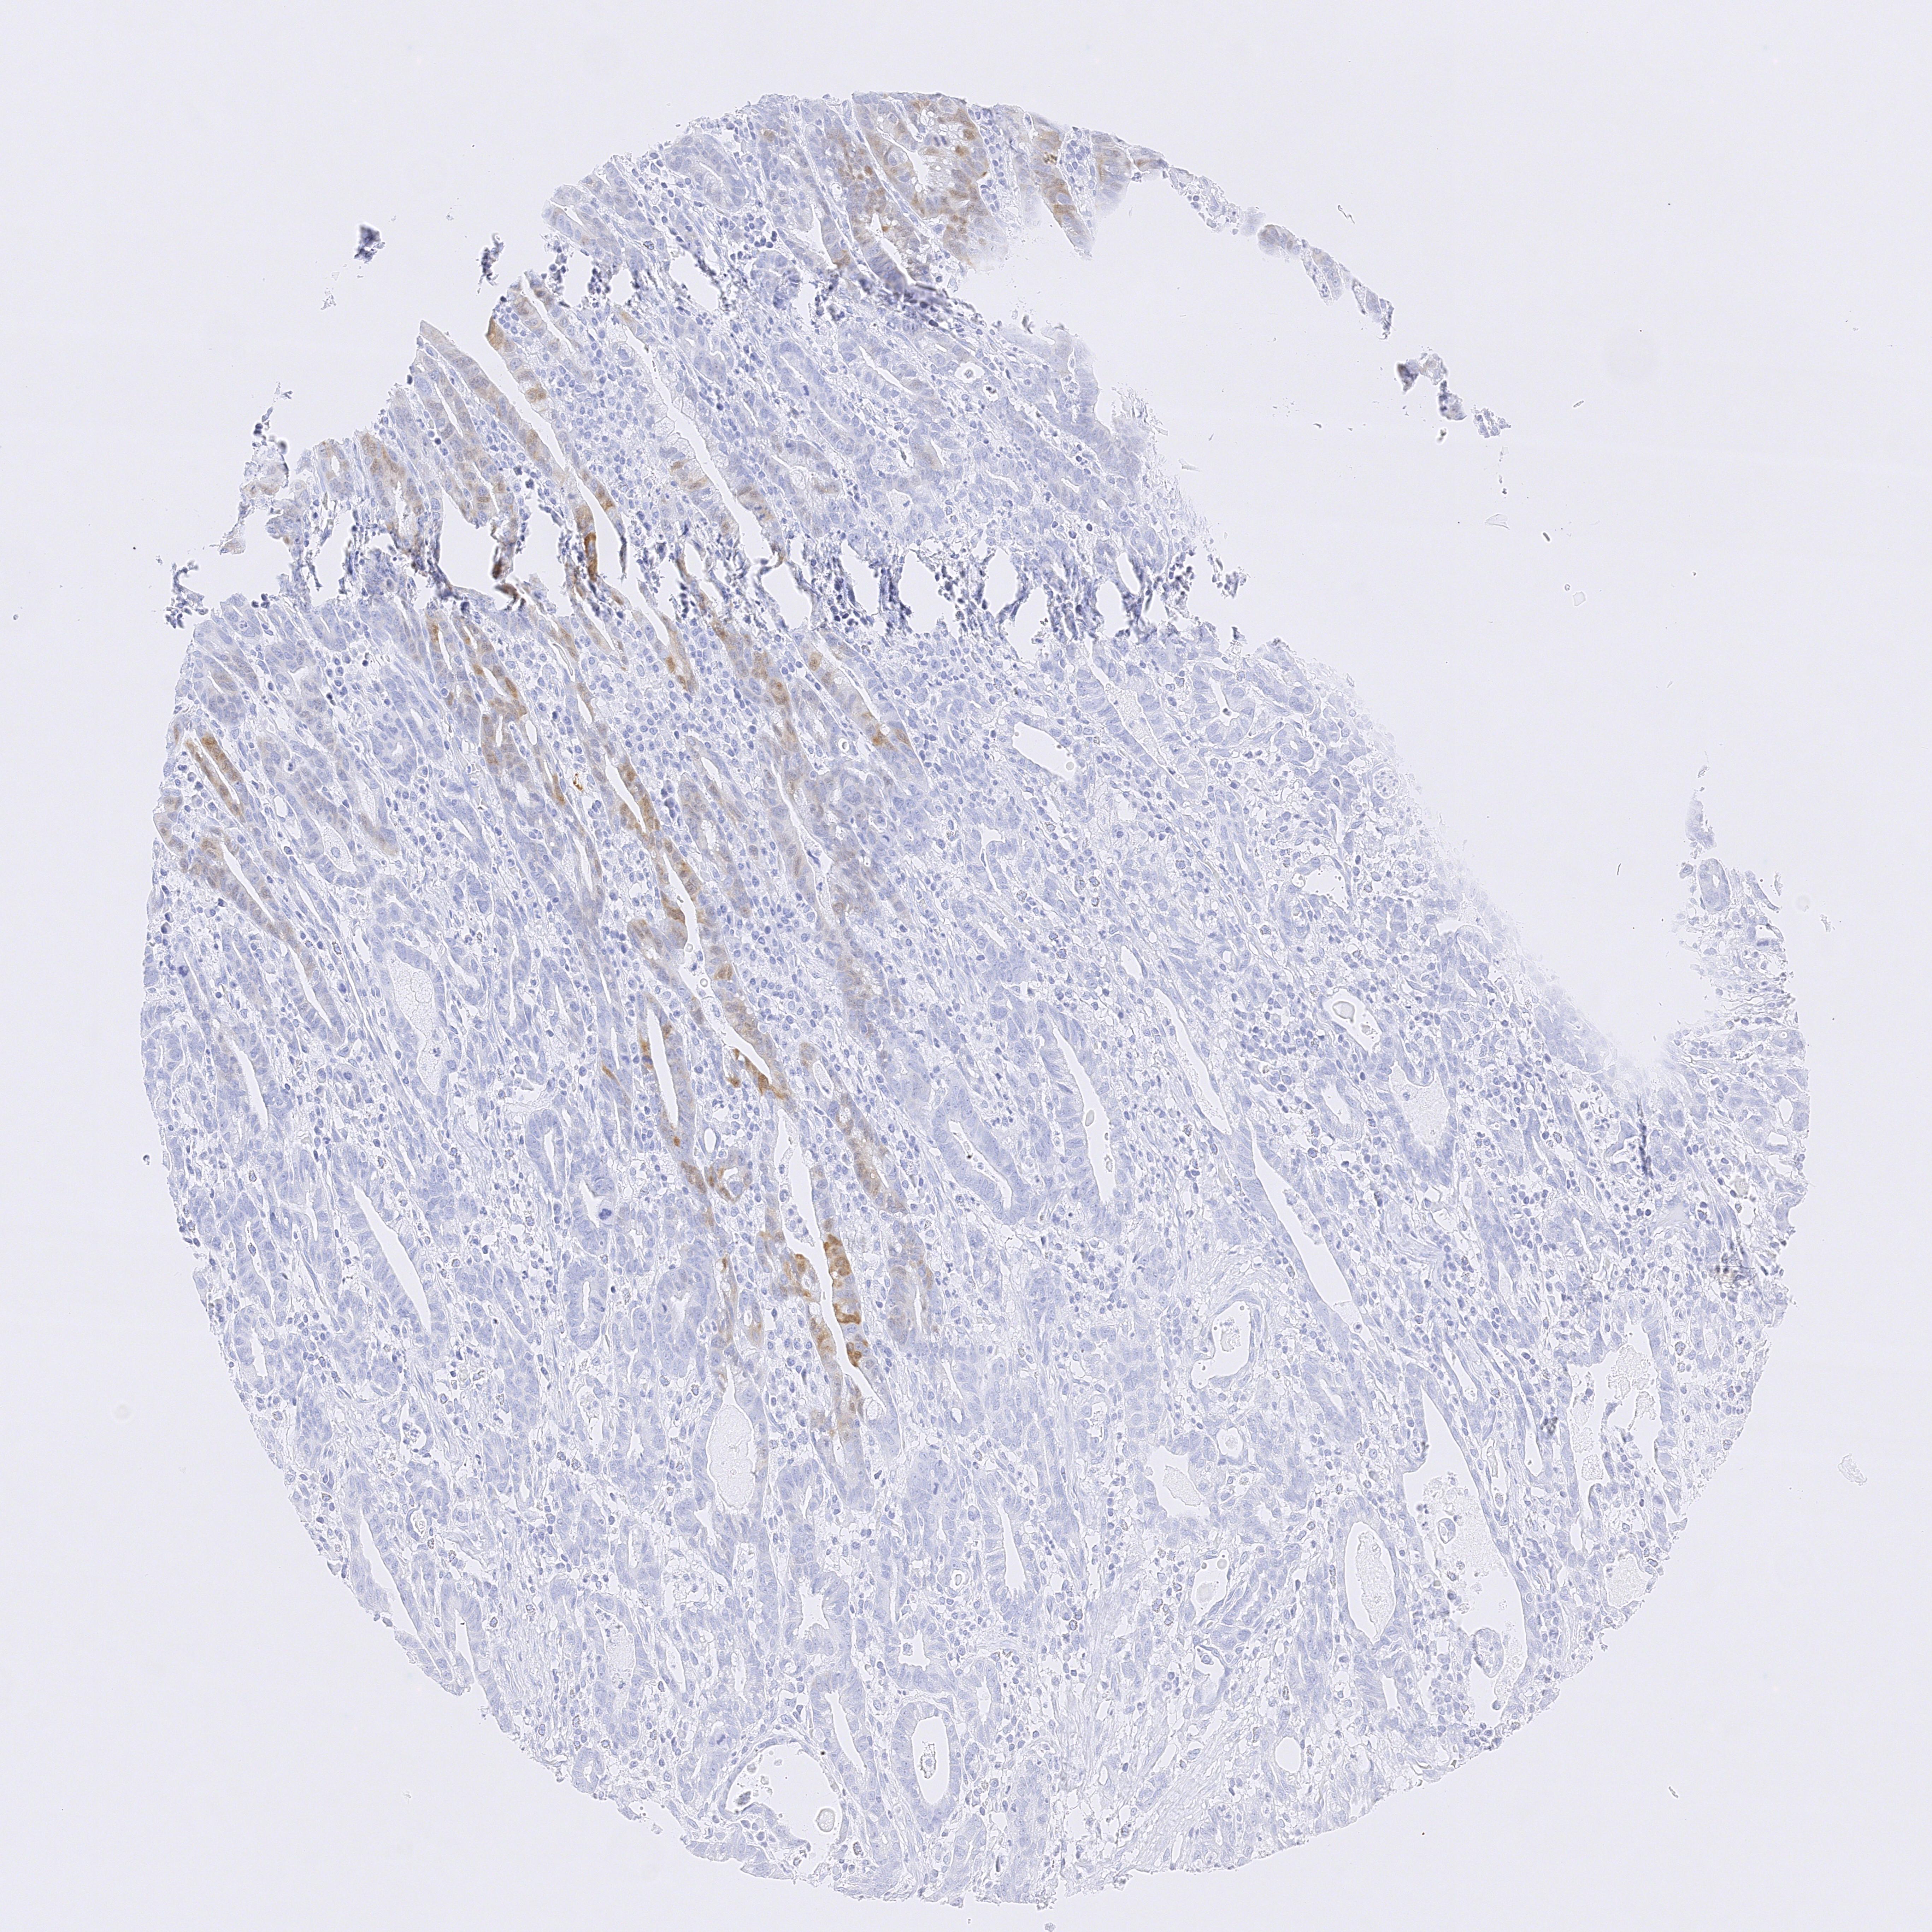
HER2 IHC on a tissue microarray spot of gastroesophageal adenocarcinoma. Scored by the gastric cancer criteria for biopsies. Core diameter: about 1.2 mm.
HER2 score: 1+
Interpretation: negative